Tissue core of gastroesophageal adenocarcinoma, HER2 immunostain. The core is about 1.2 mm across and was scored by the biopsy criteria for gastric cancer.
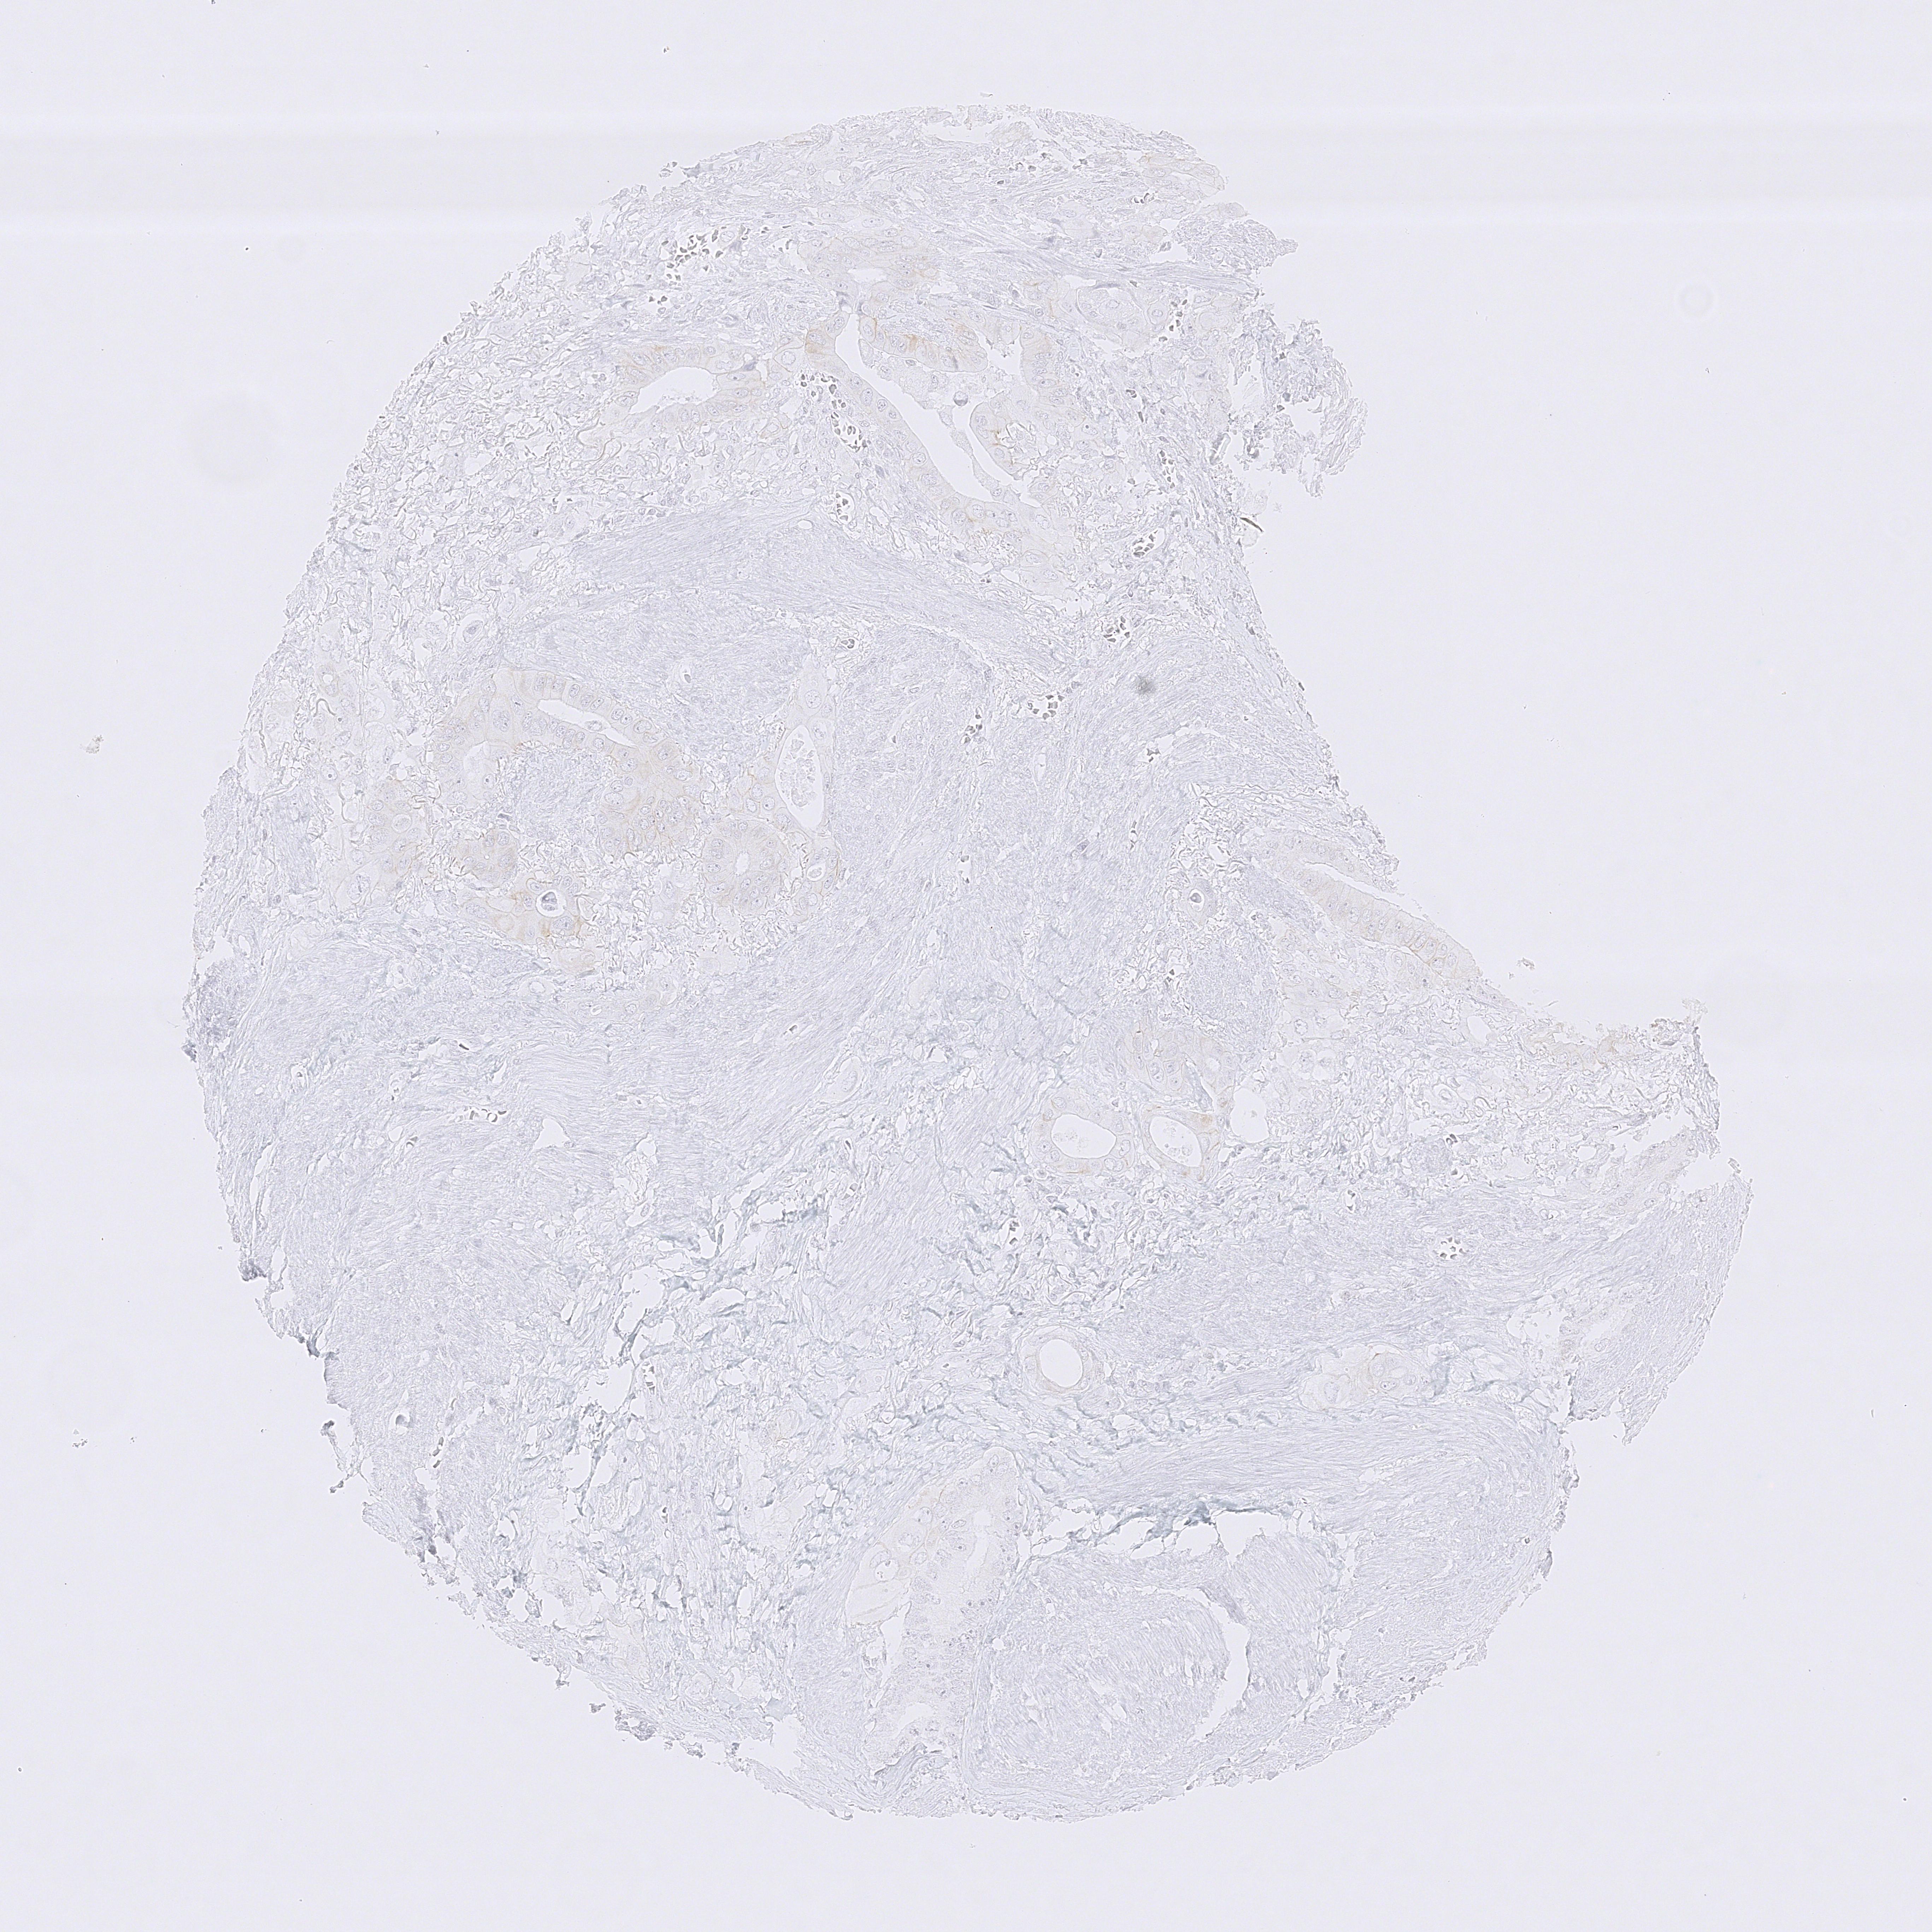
HER2 score: 0
Interpretation: negative